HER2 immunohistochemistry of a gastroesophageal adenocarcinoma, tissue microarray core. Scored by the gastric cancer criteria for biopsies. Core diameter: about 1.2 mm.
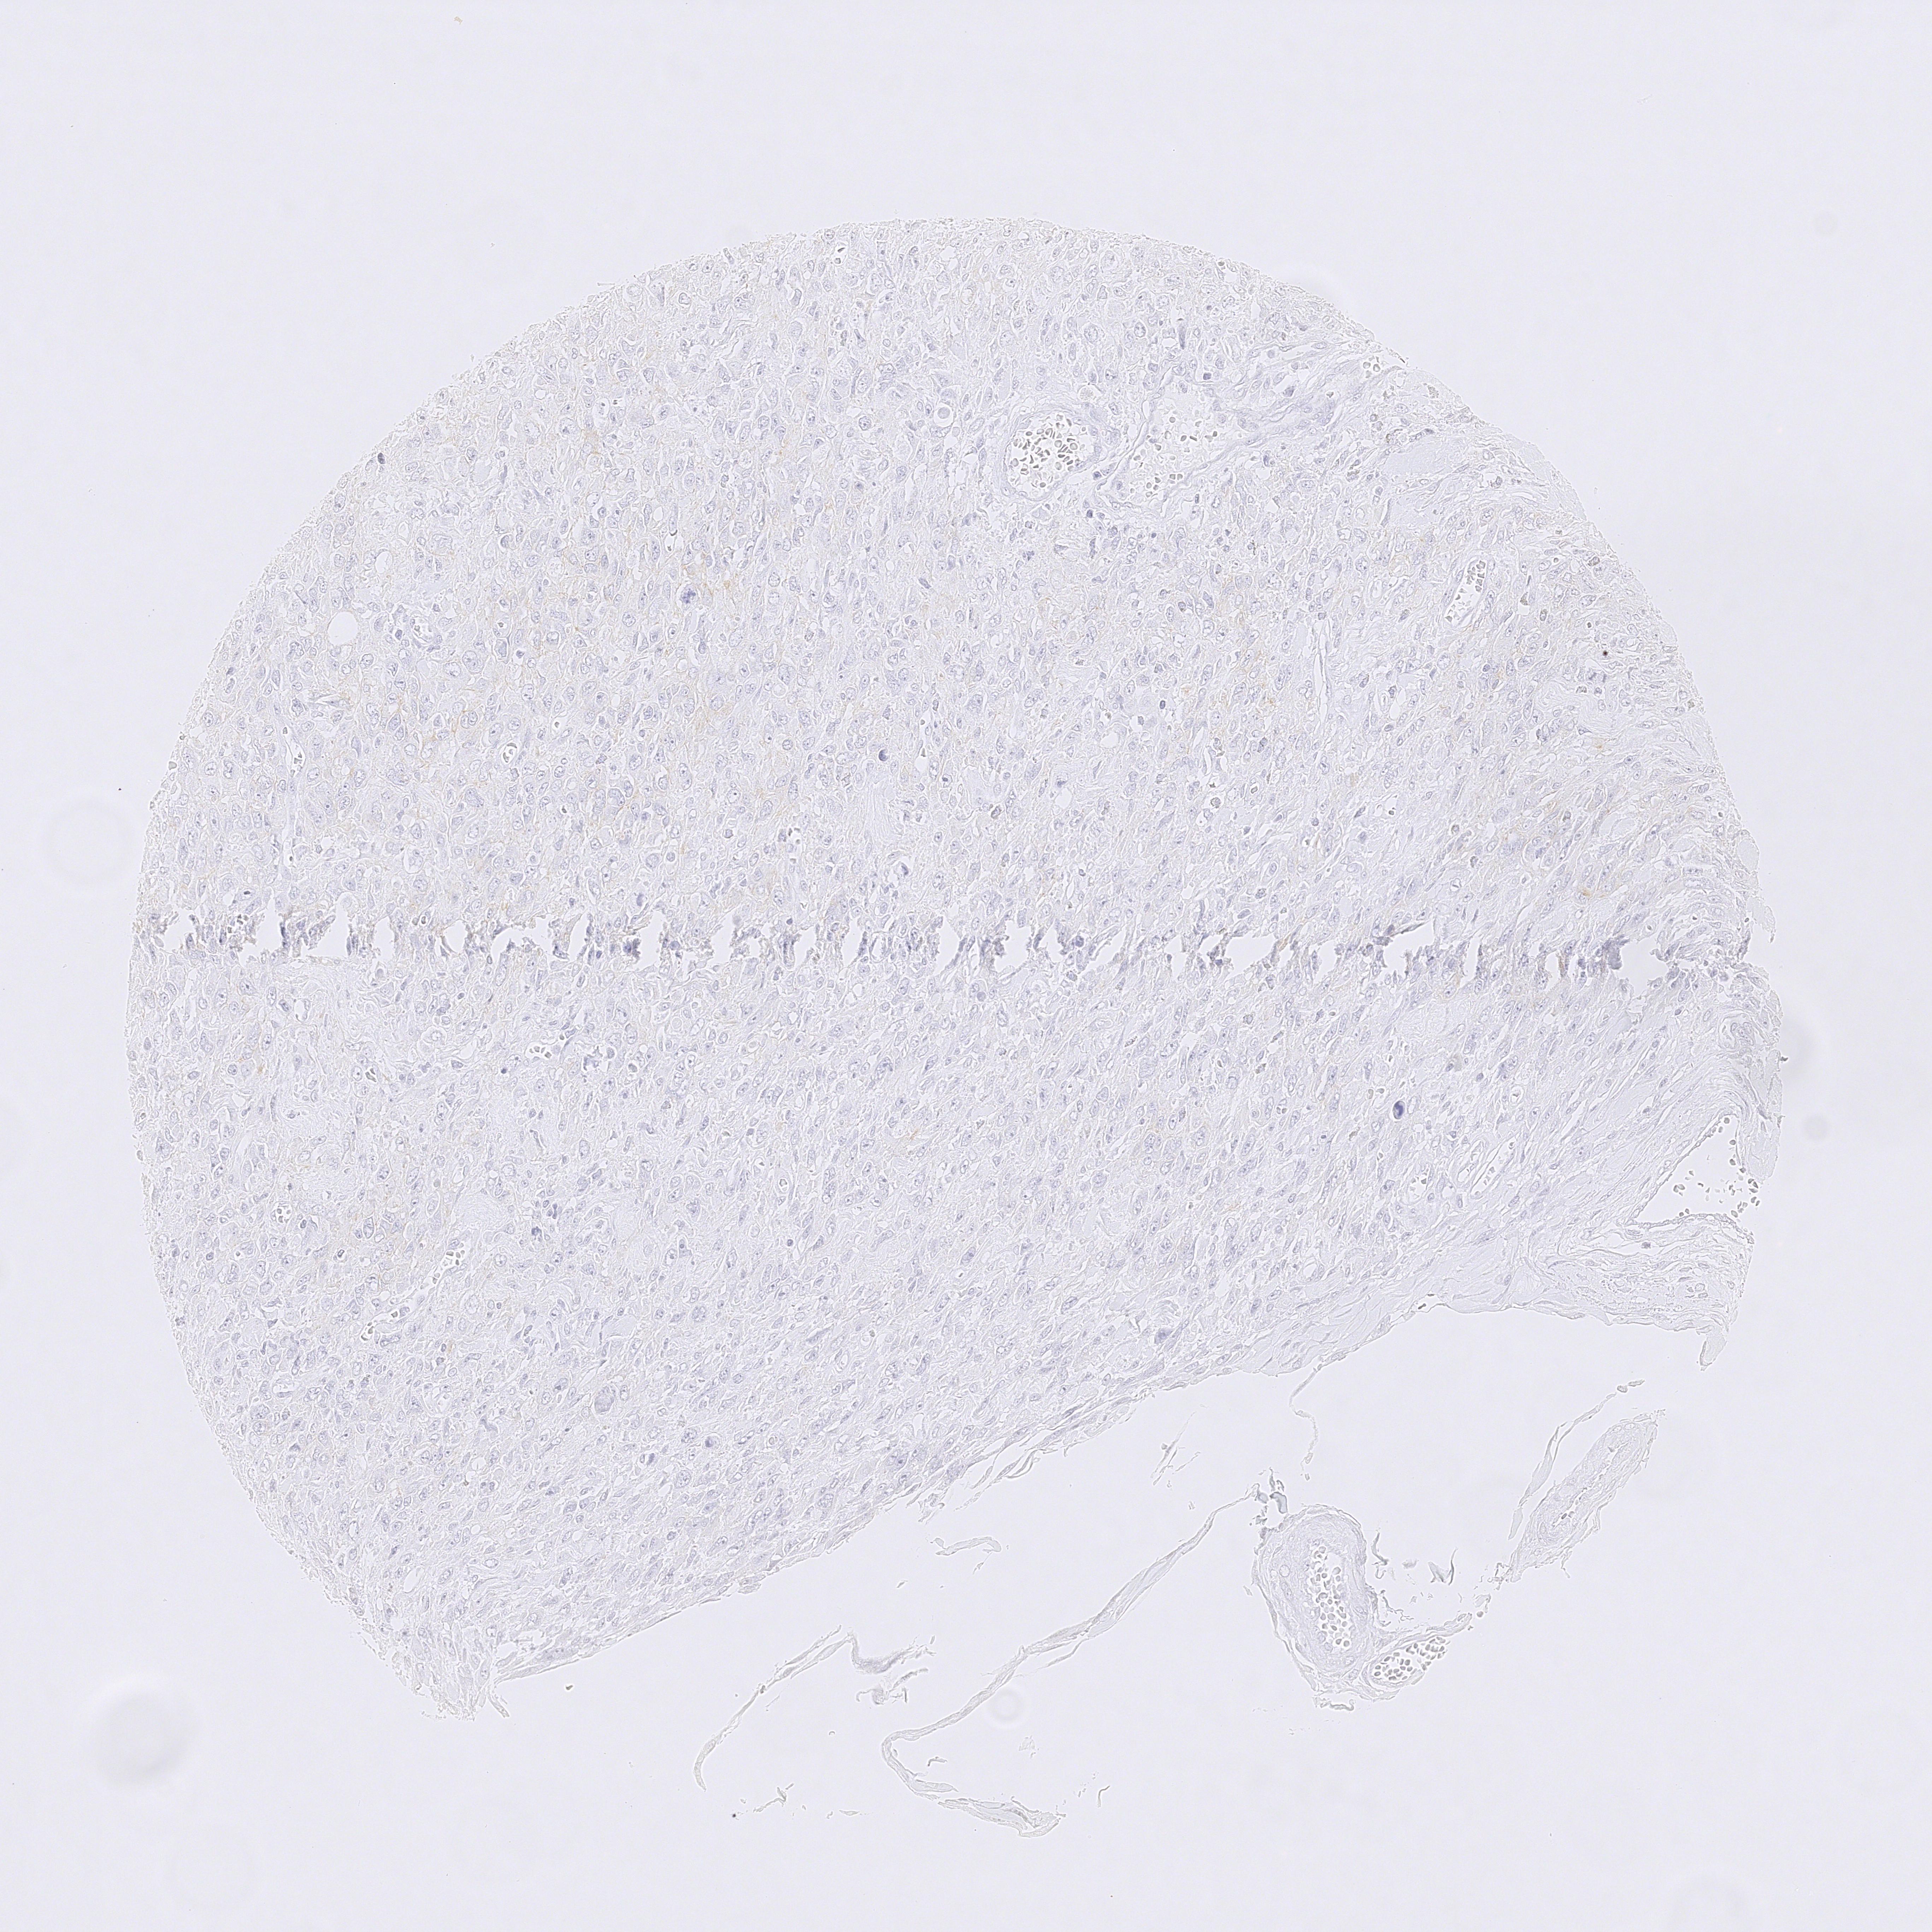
Negative for HER2 by immunohistochemistry (score 0).